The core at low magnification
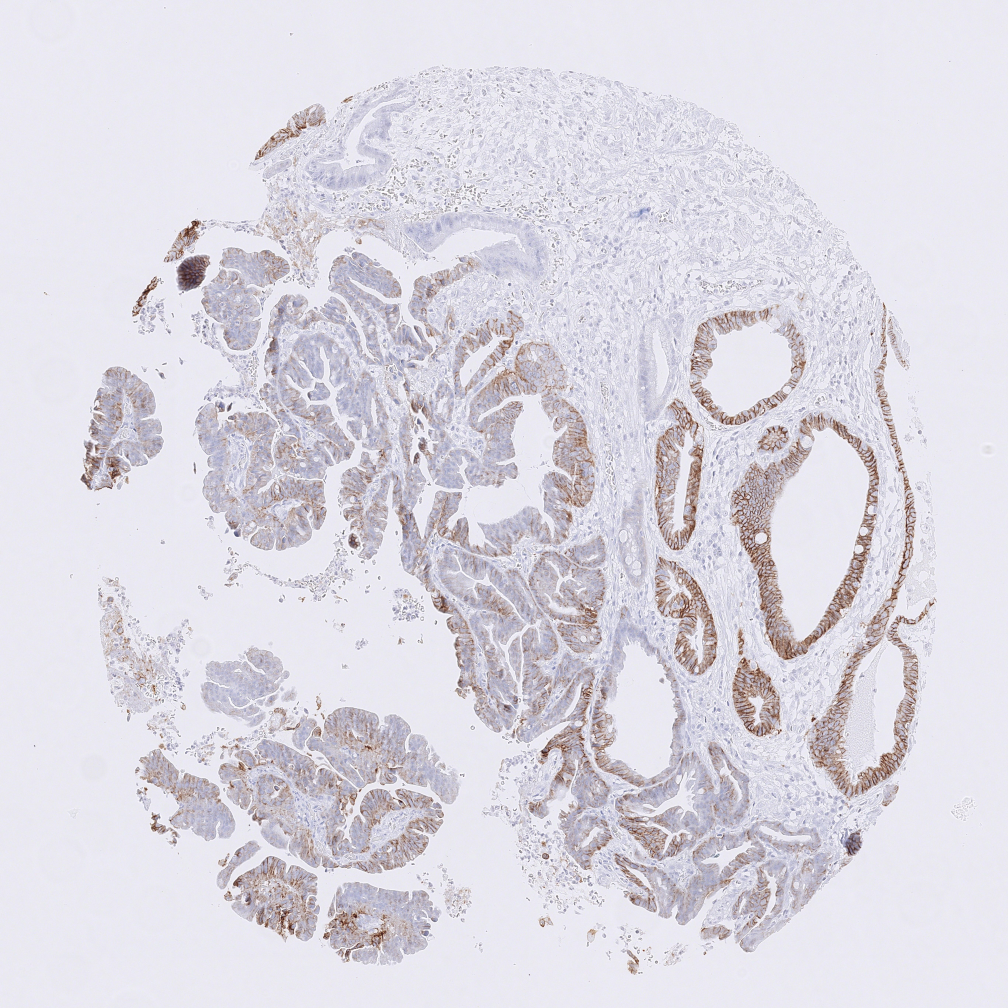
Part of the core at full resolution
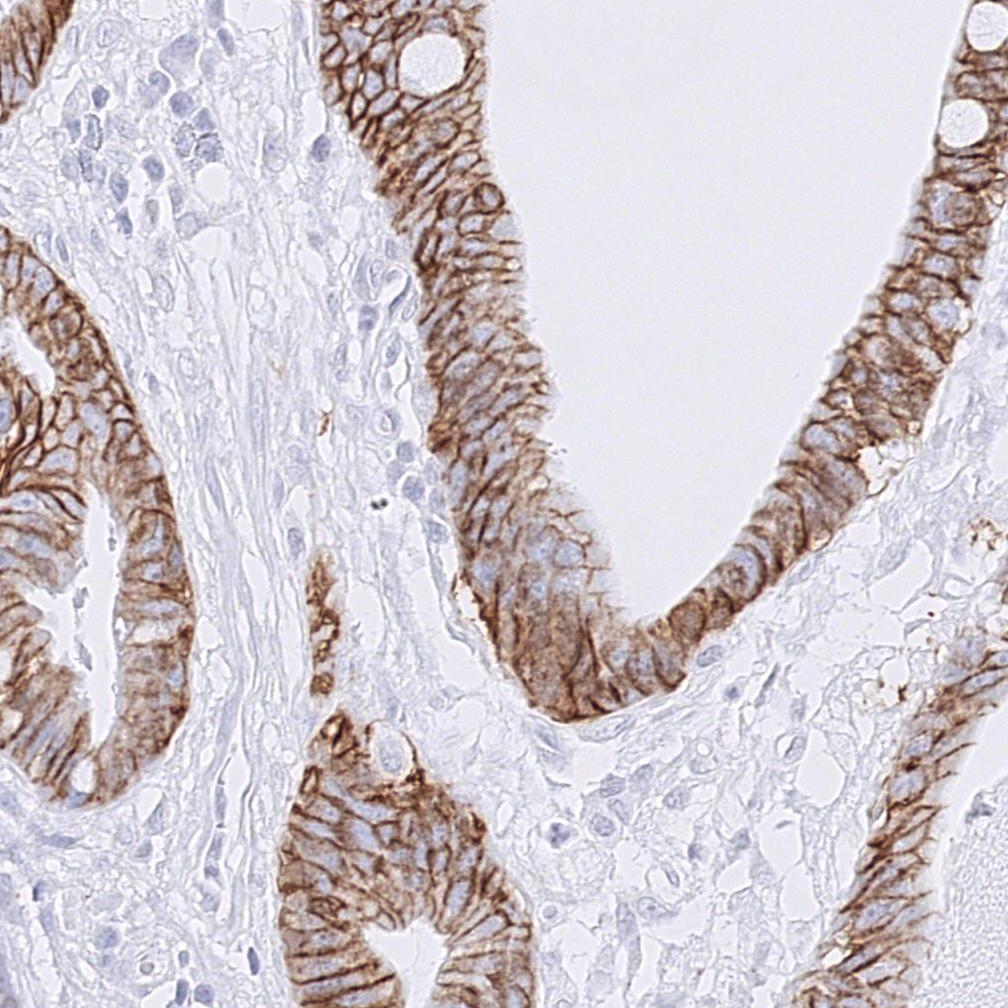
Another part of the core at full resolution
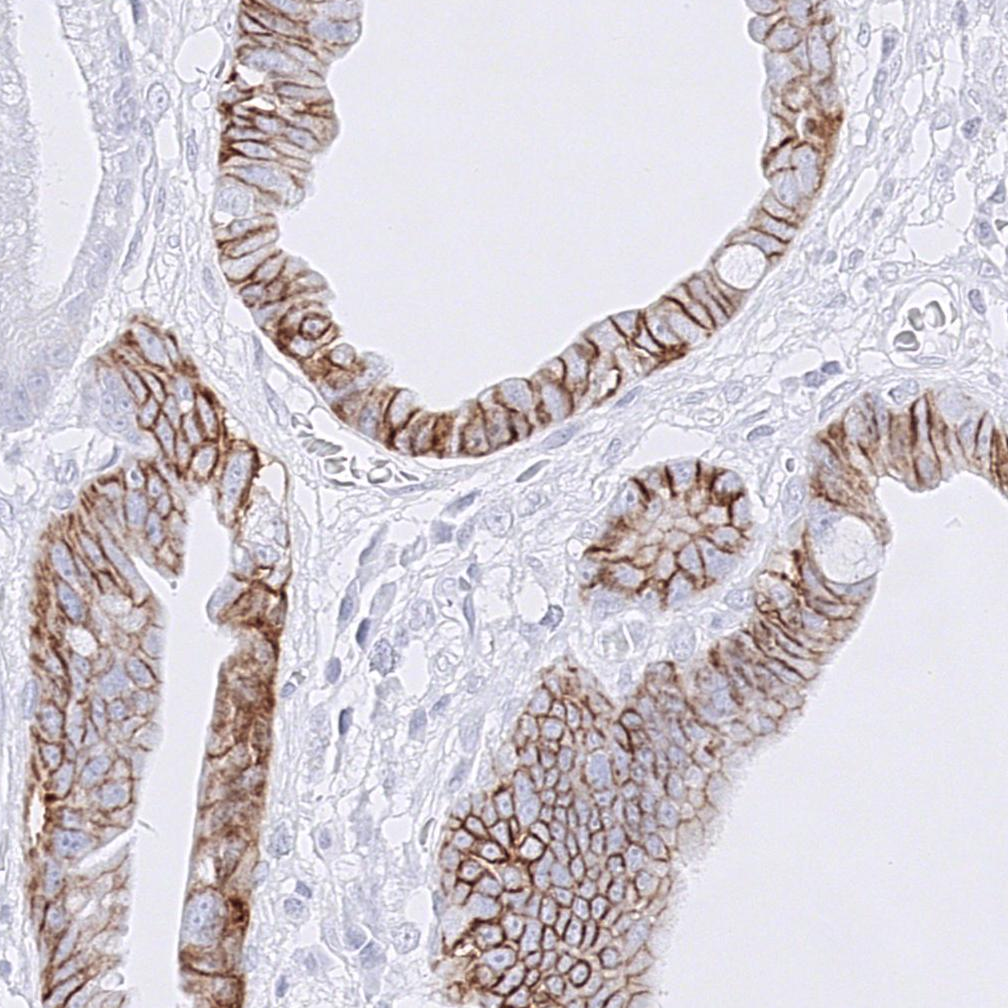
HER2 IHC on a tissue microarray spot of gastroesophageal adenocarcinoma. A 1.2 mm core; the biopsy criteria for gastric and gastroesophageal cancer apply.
HER2 score: 3+
Interpretation: positive